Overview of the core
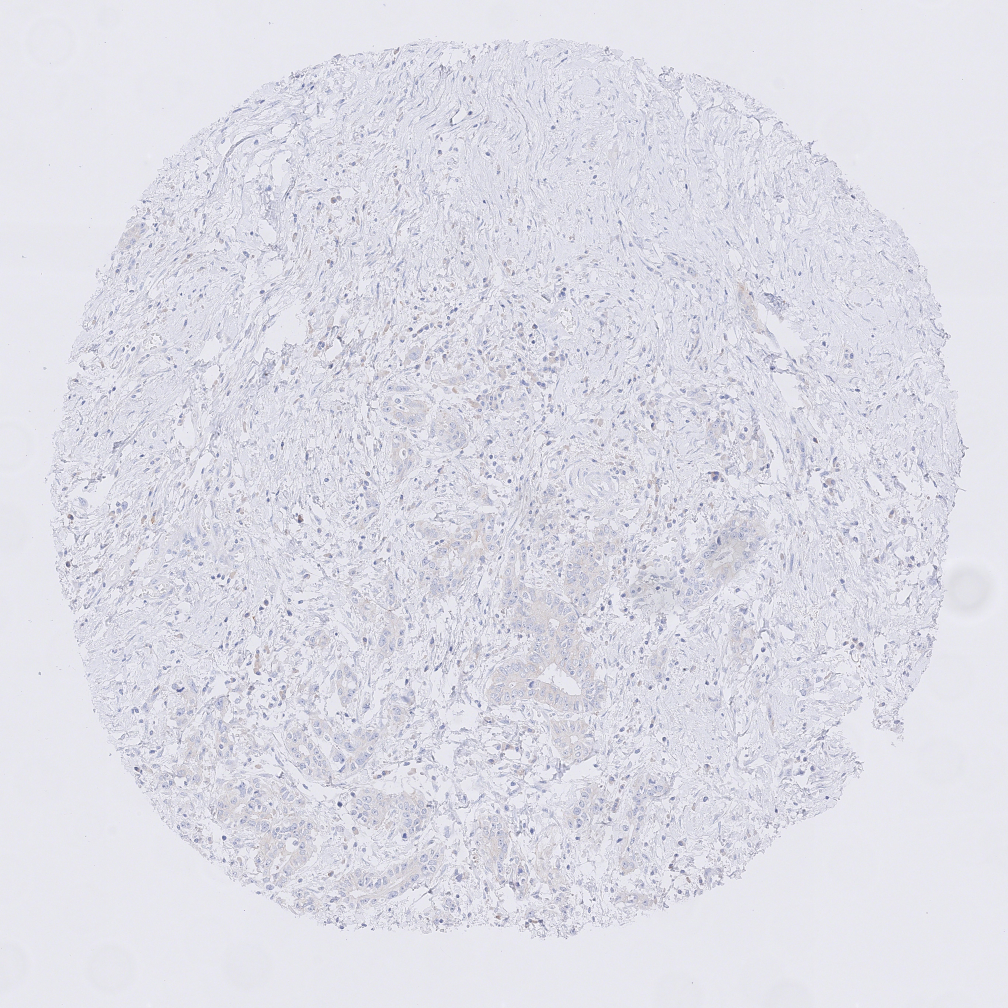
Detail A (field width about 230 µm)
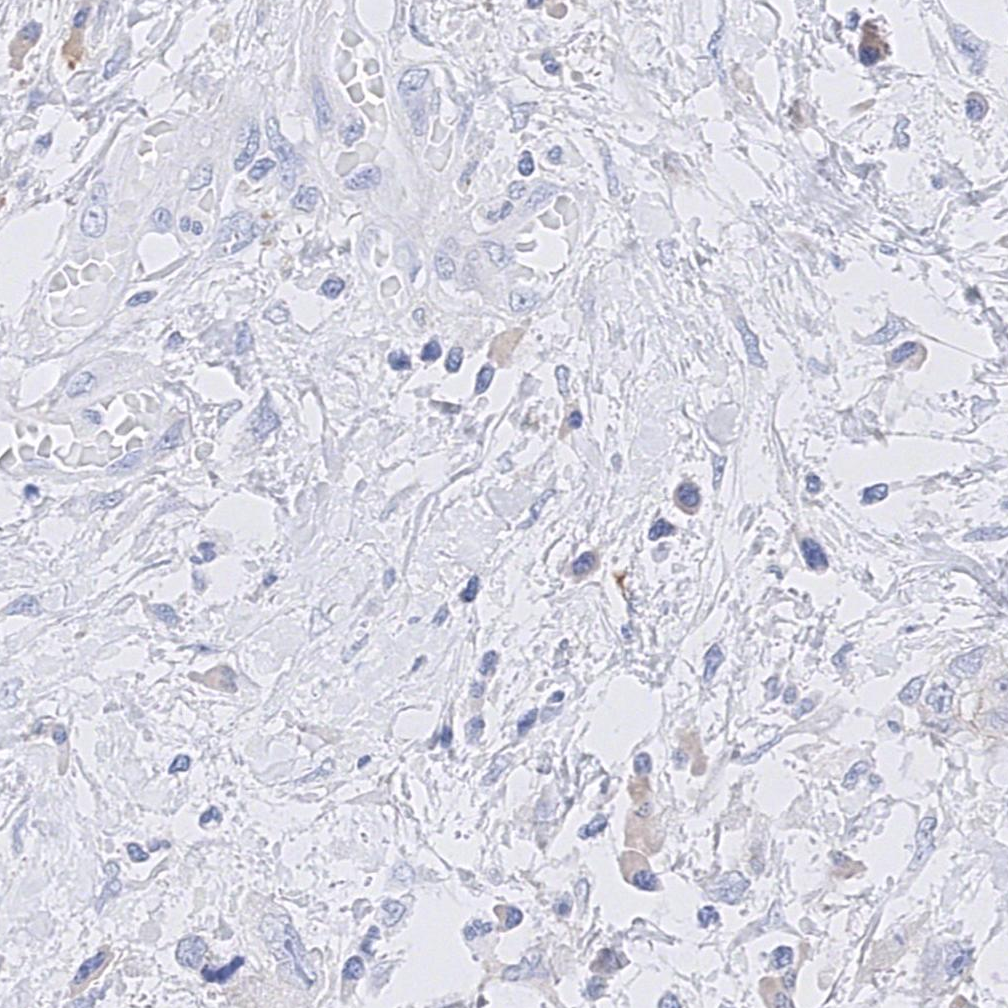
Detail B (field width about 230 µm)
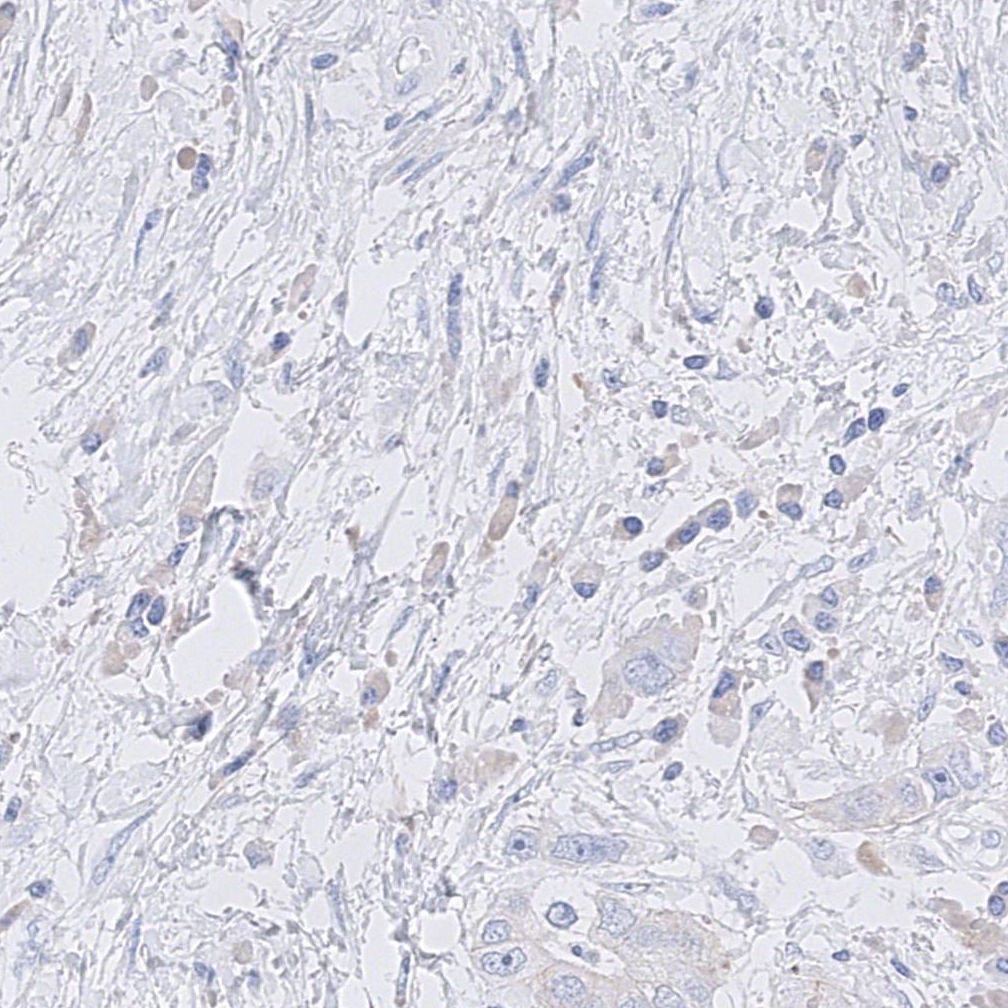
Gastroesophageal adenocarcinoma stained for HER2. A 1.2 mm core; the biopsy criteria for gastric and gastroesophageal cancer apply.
This core's HER2 status is negative.